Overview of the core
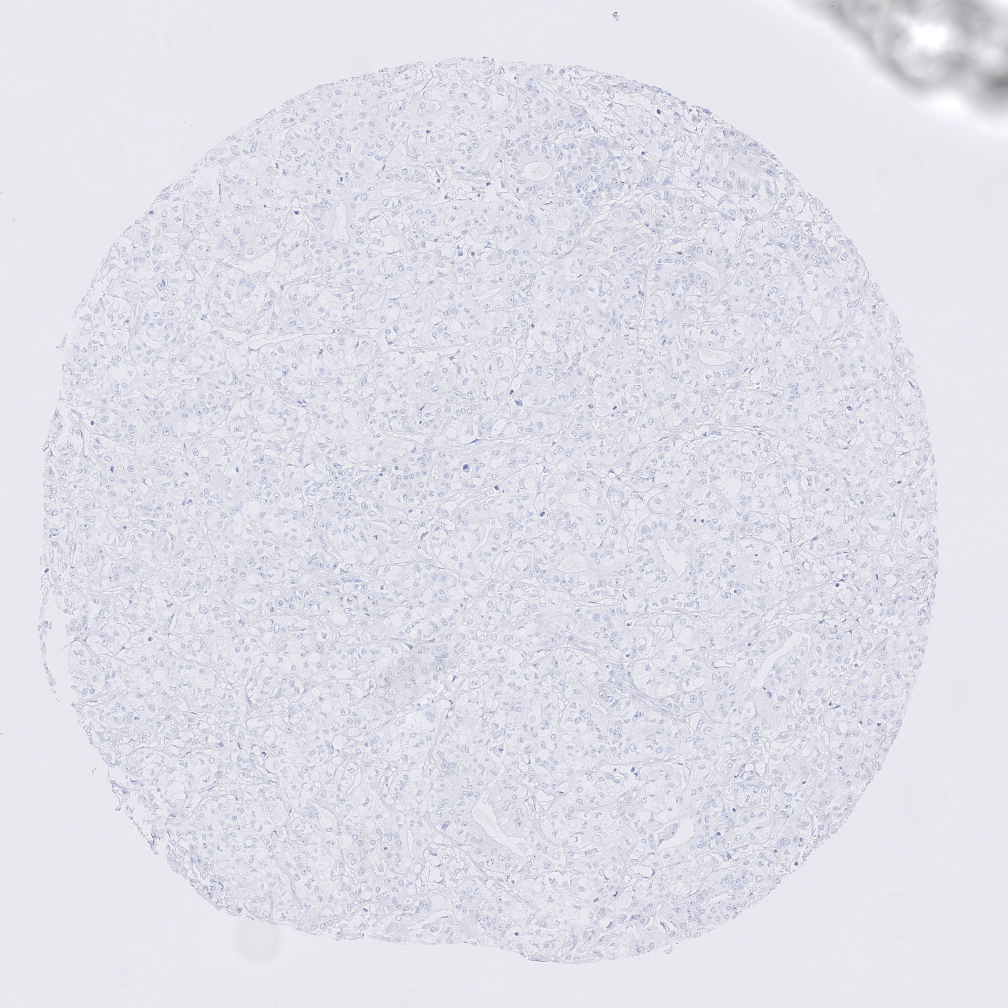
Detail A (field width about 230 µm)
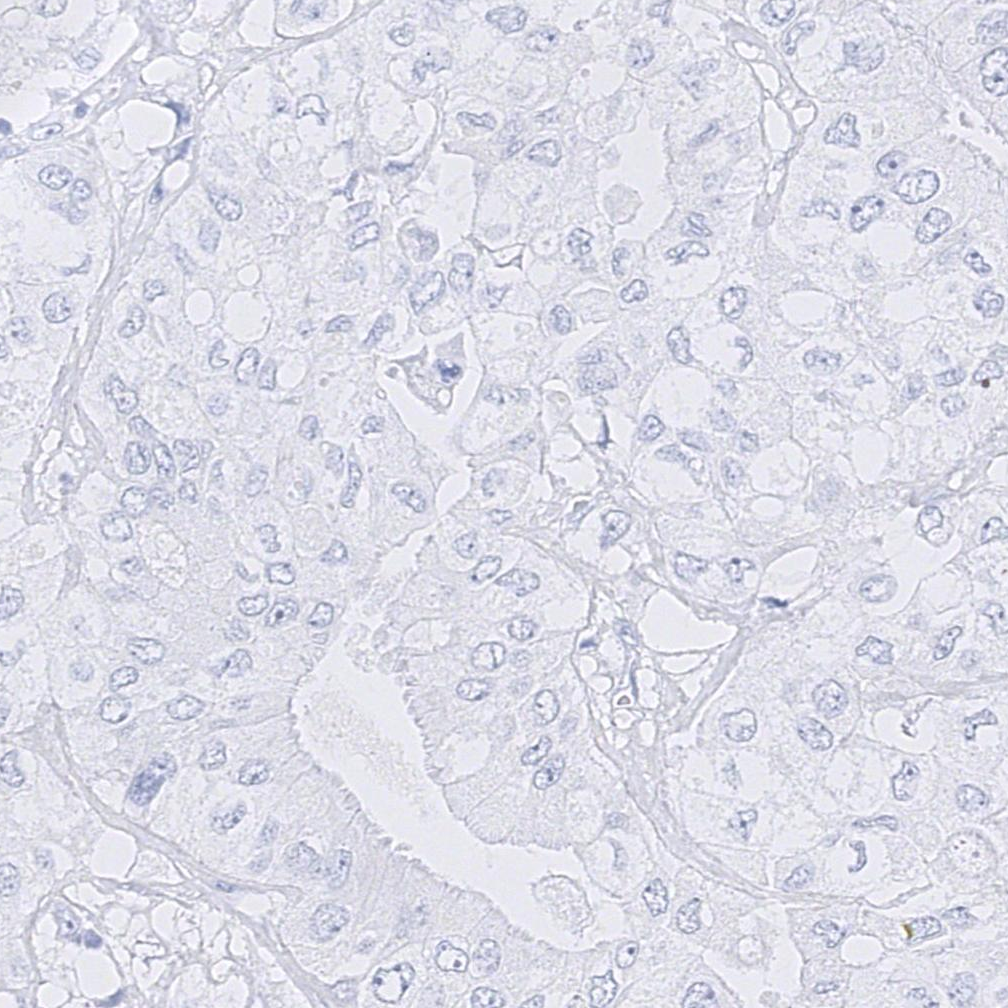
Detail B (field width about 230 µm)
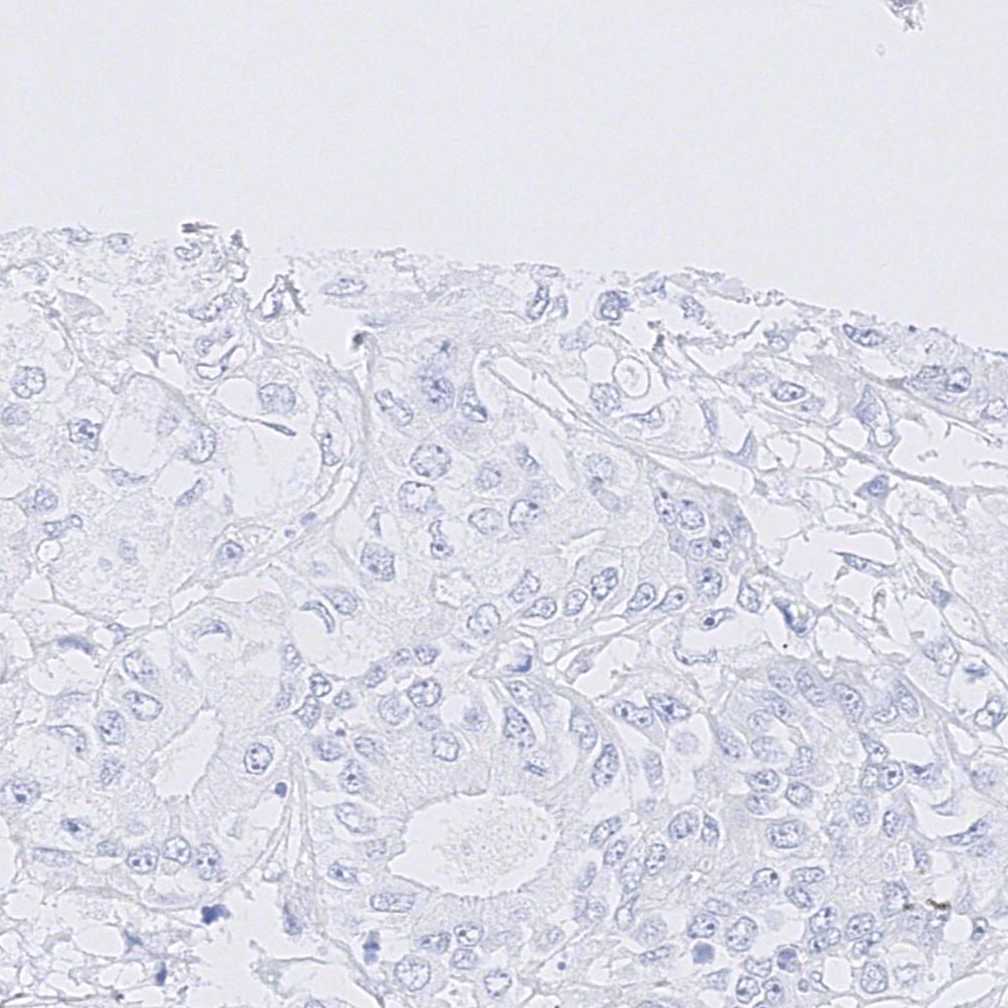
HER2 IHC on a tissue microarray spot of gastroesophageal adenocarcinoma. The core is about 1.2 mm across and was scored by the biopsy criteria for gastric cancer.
{"her2_status": "negative"}